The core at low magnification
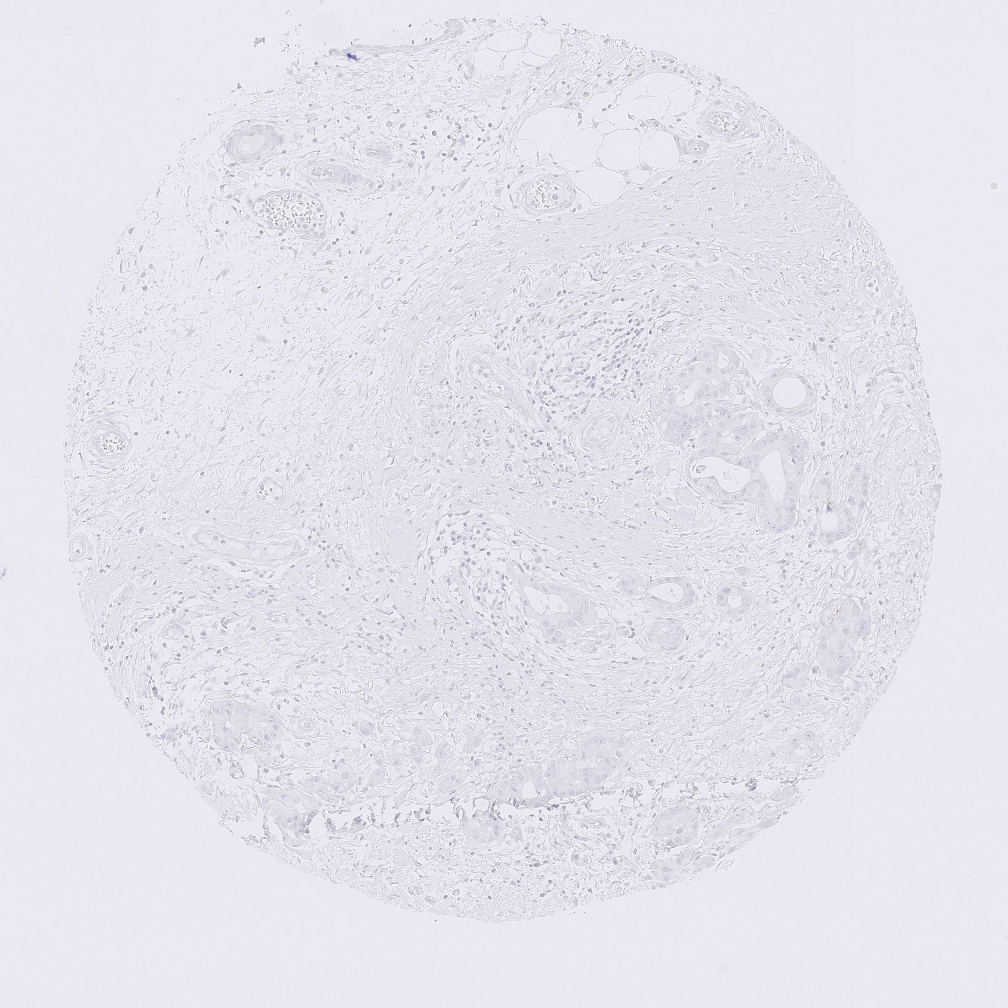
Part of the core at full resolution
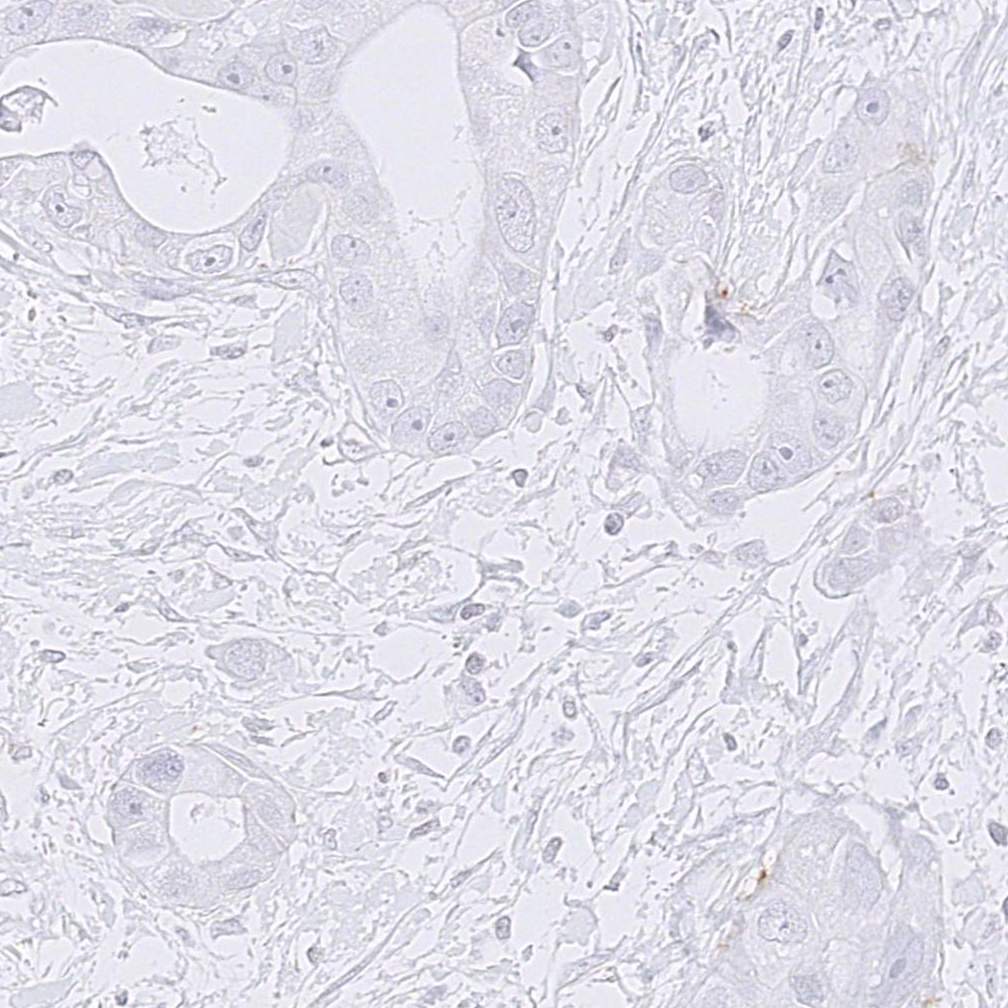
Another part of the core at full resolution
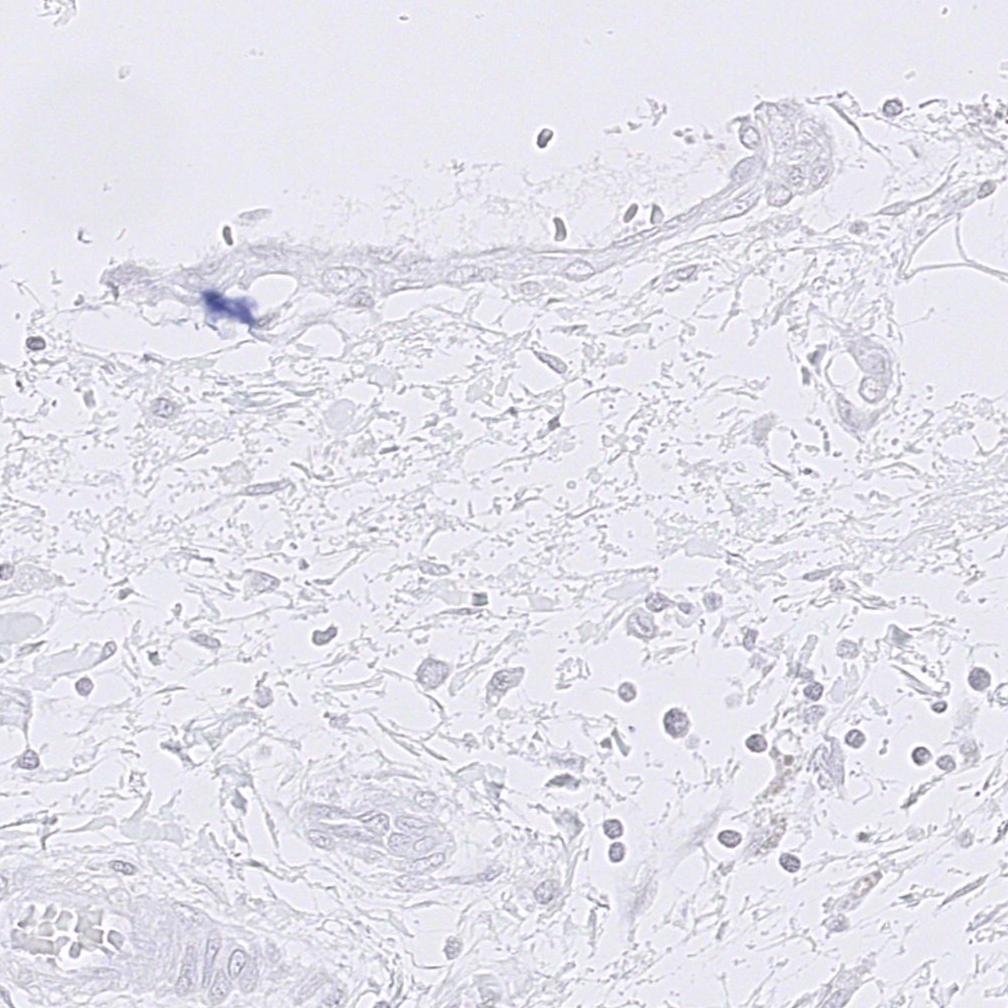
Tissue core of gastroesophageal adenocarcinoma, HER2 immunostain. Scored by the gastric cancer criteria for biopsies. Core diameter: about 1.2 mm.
HER2 IHC score: 0
Interpretation: negative